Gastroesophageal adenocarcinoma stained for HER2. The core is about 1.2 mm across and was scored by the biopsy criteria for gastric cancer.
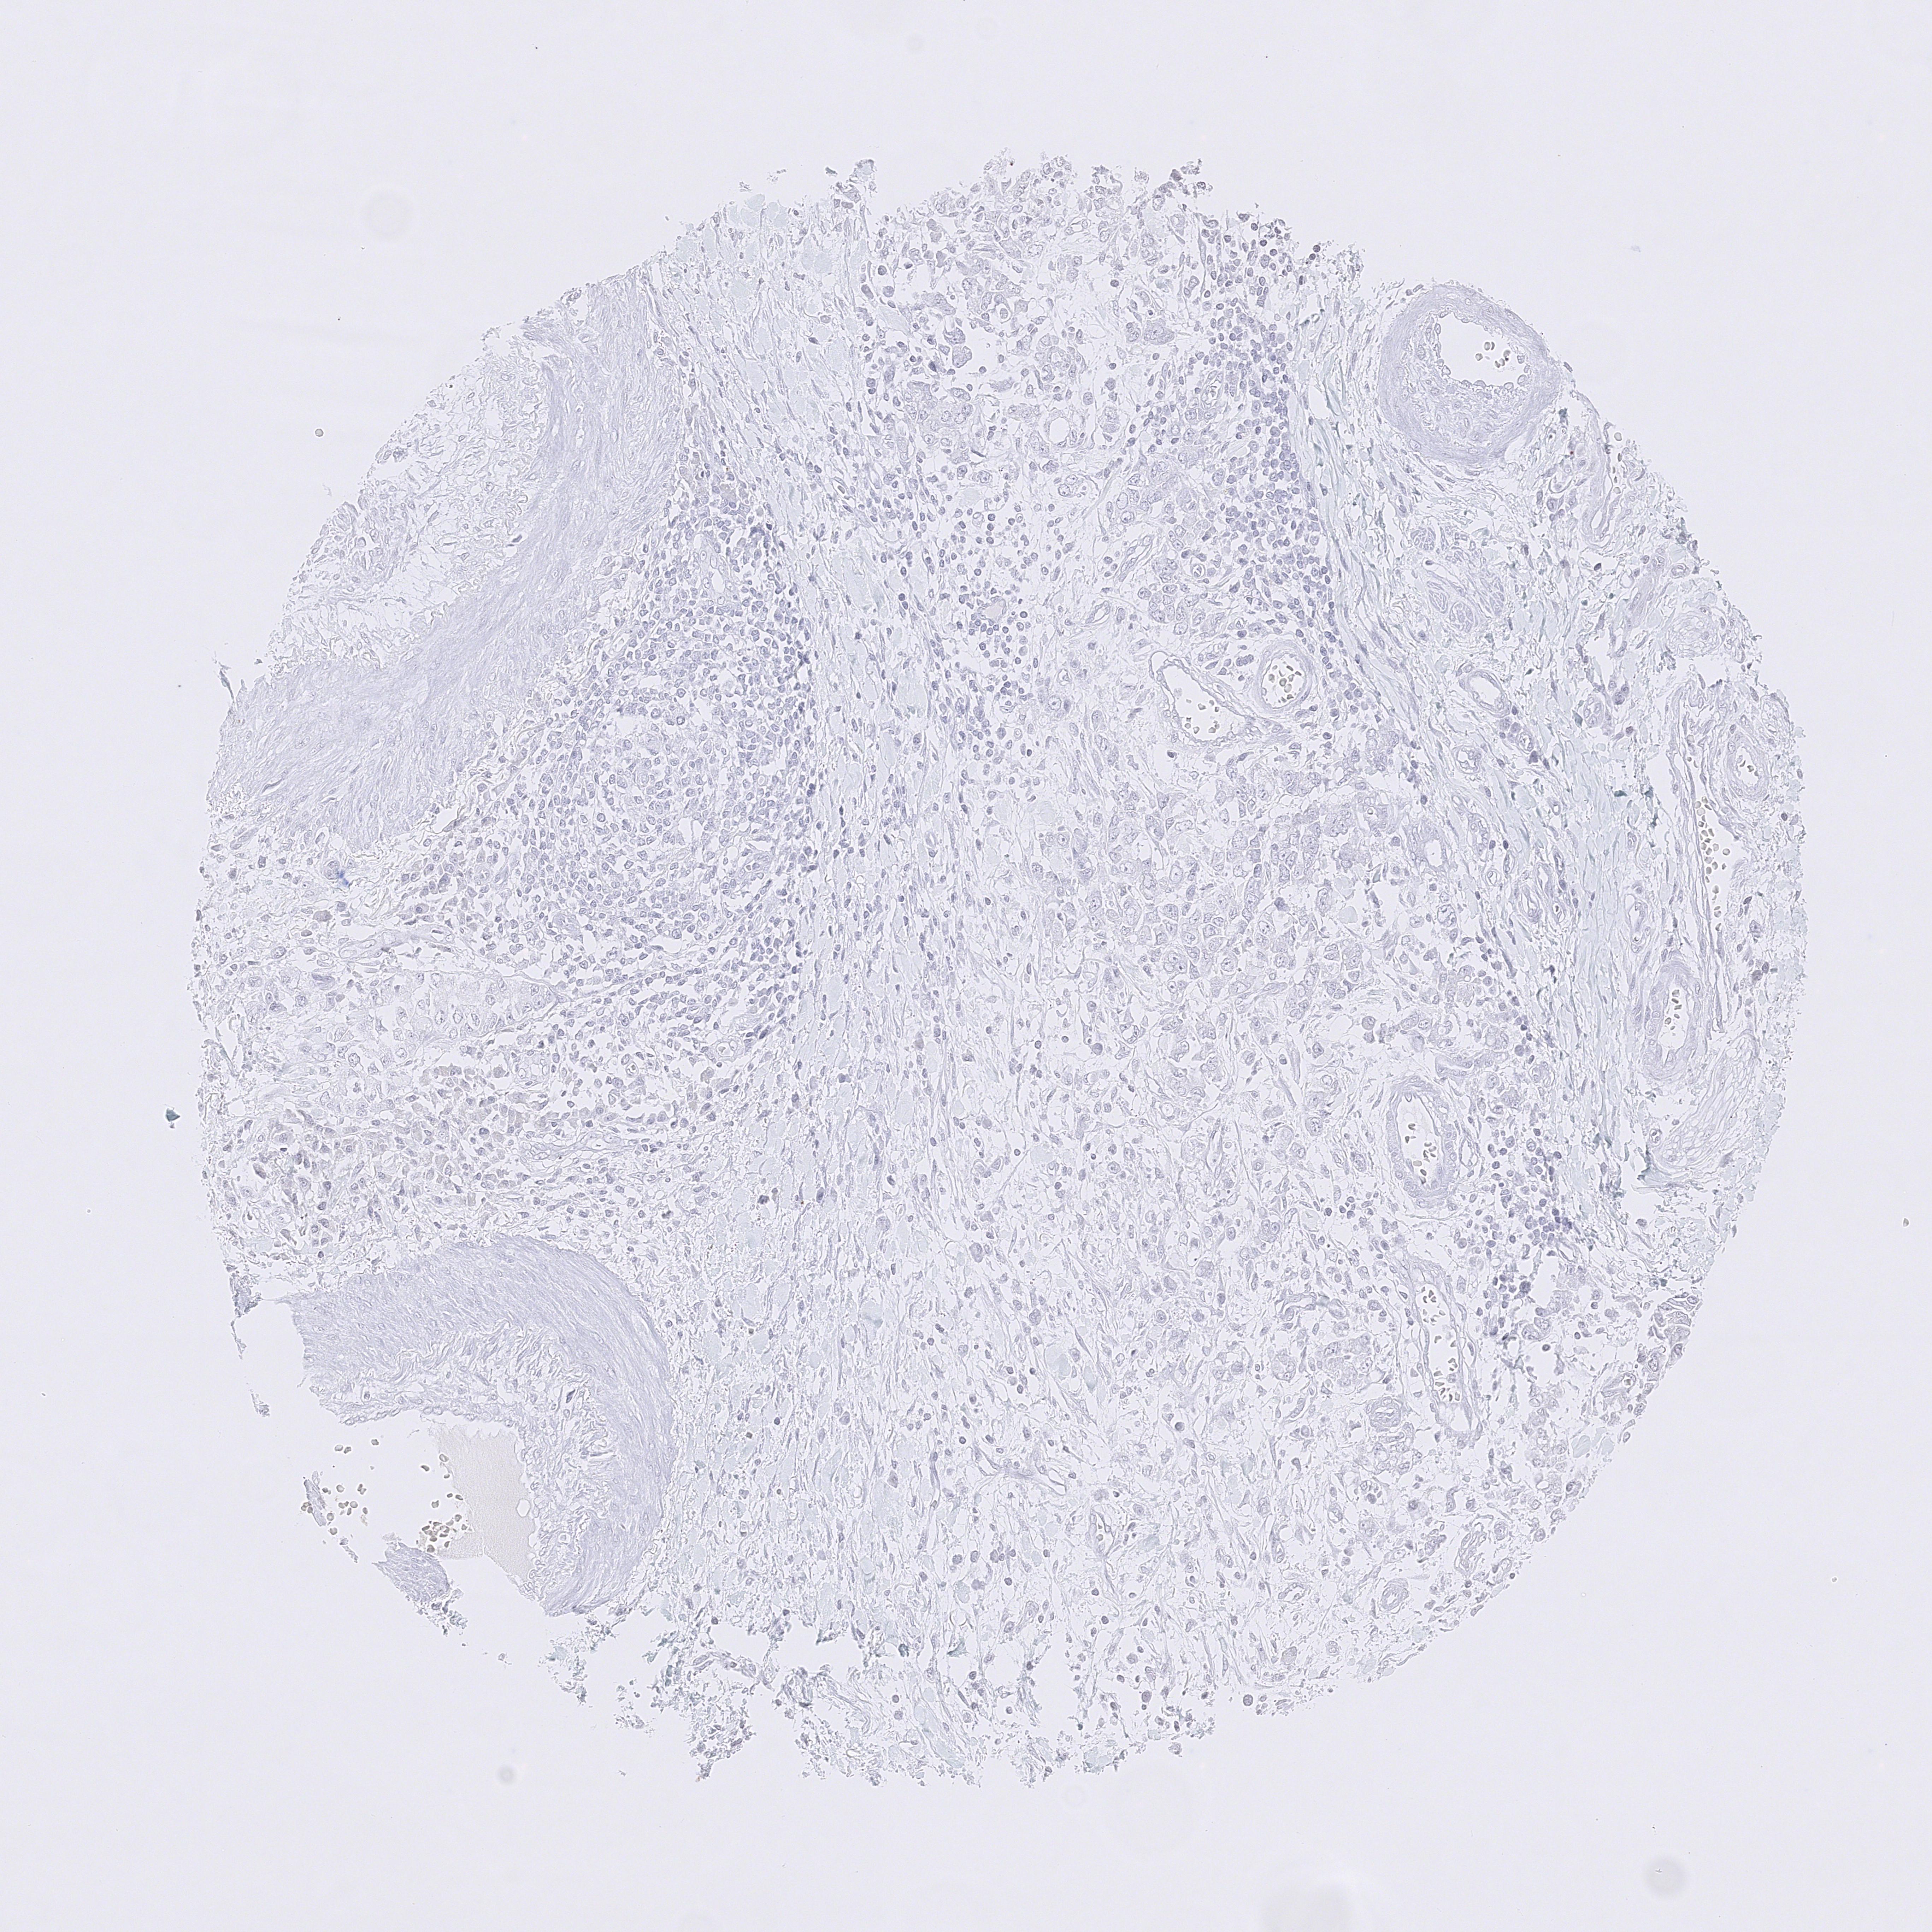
HER2 score: 0
Interpretation: negative